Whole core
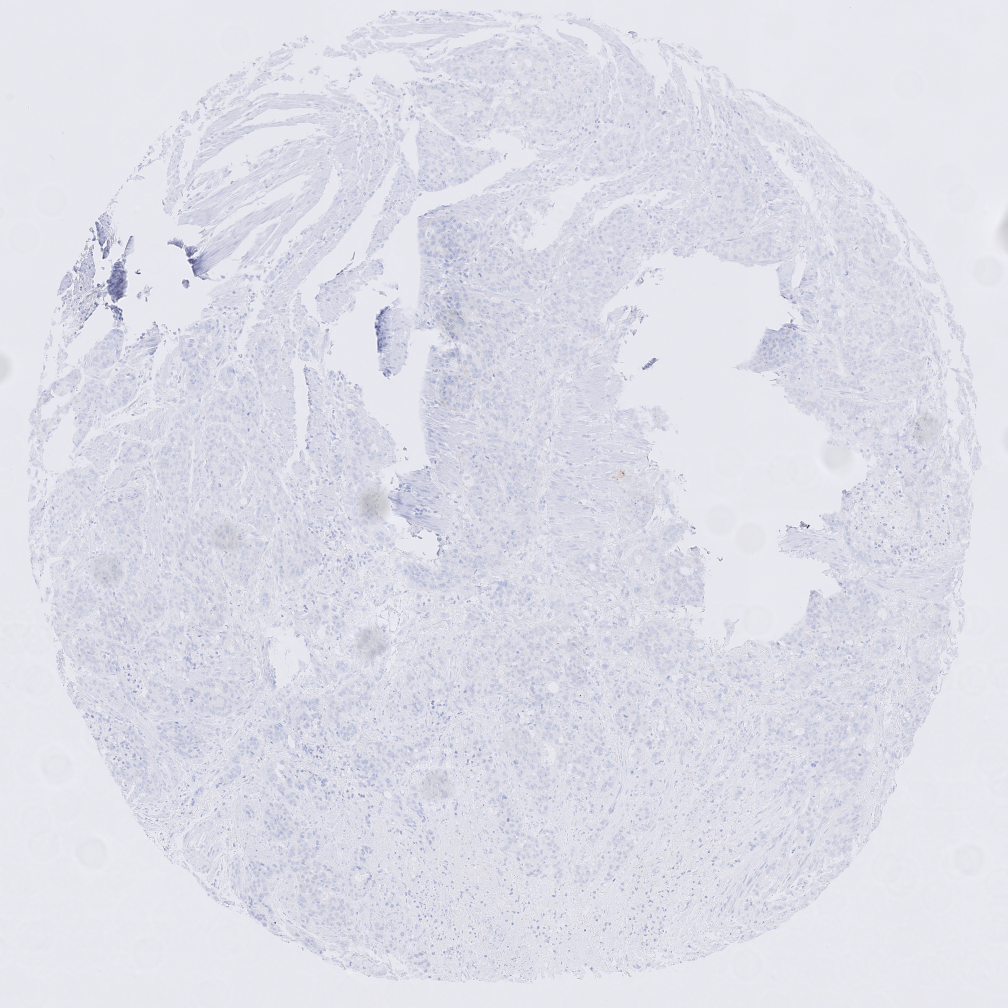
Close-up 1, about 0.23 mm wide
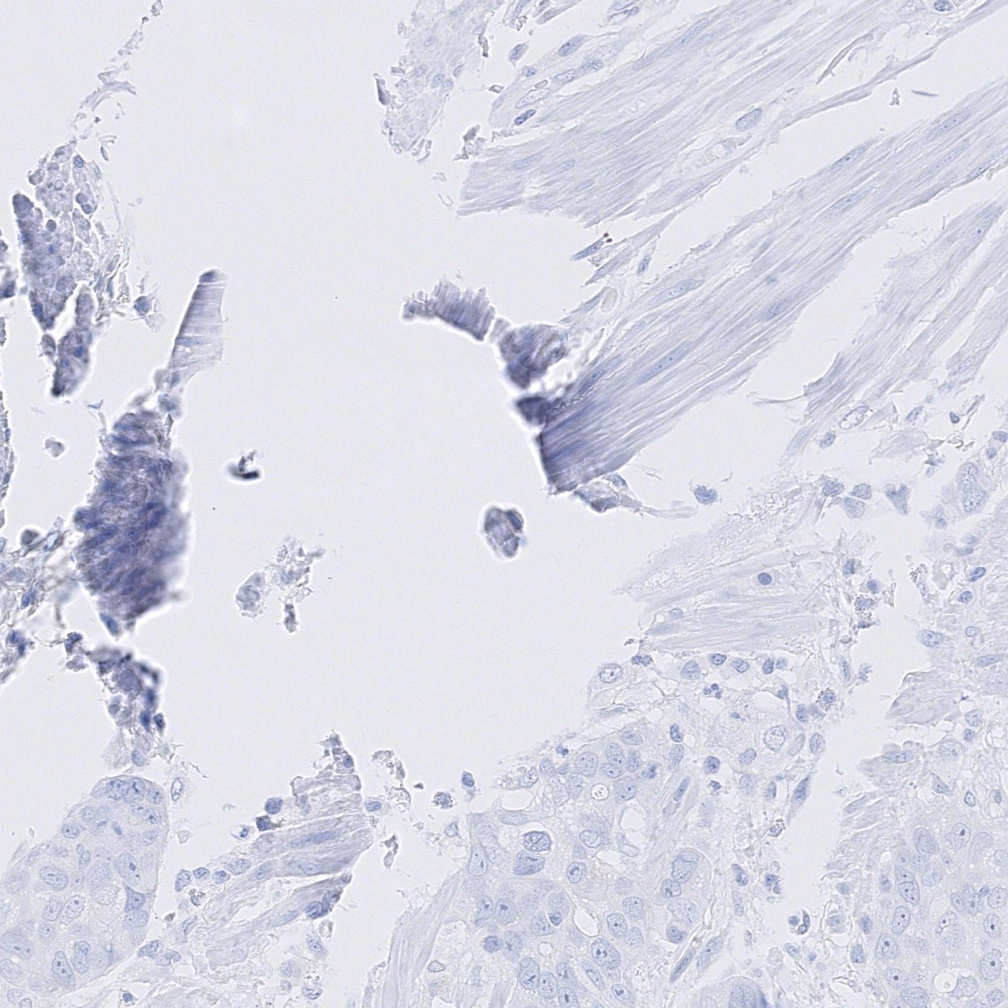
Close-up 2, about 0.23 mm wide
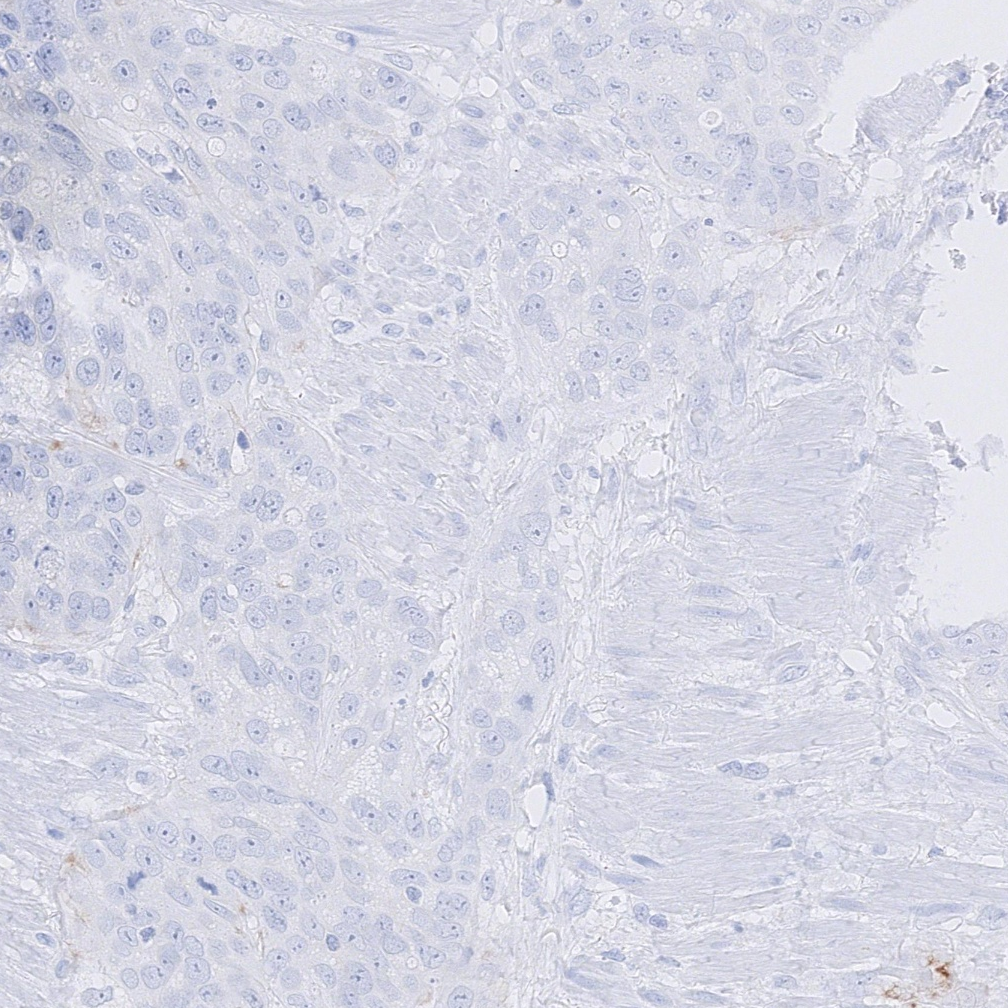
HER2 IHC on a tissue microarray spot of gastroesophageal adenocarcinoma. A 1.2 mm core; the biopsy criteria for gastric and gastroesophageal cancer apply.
HER2 status: negative.